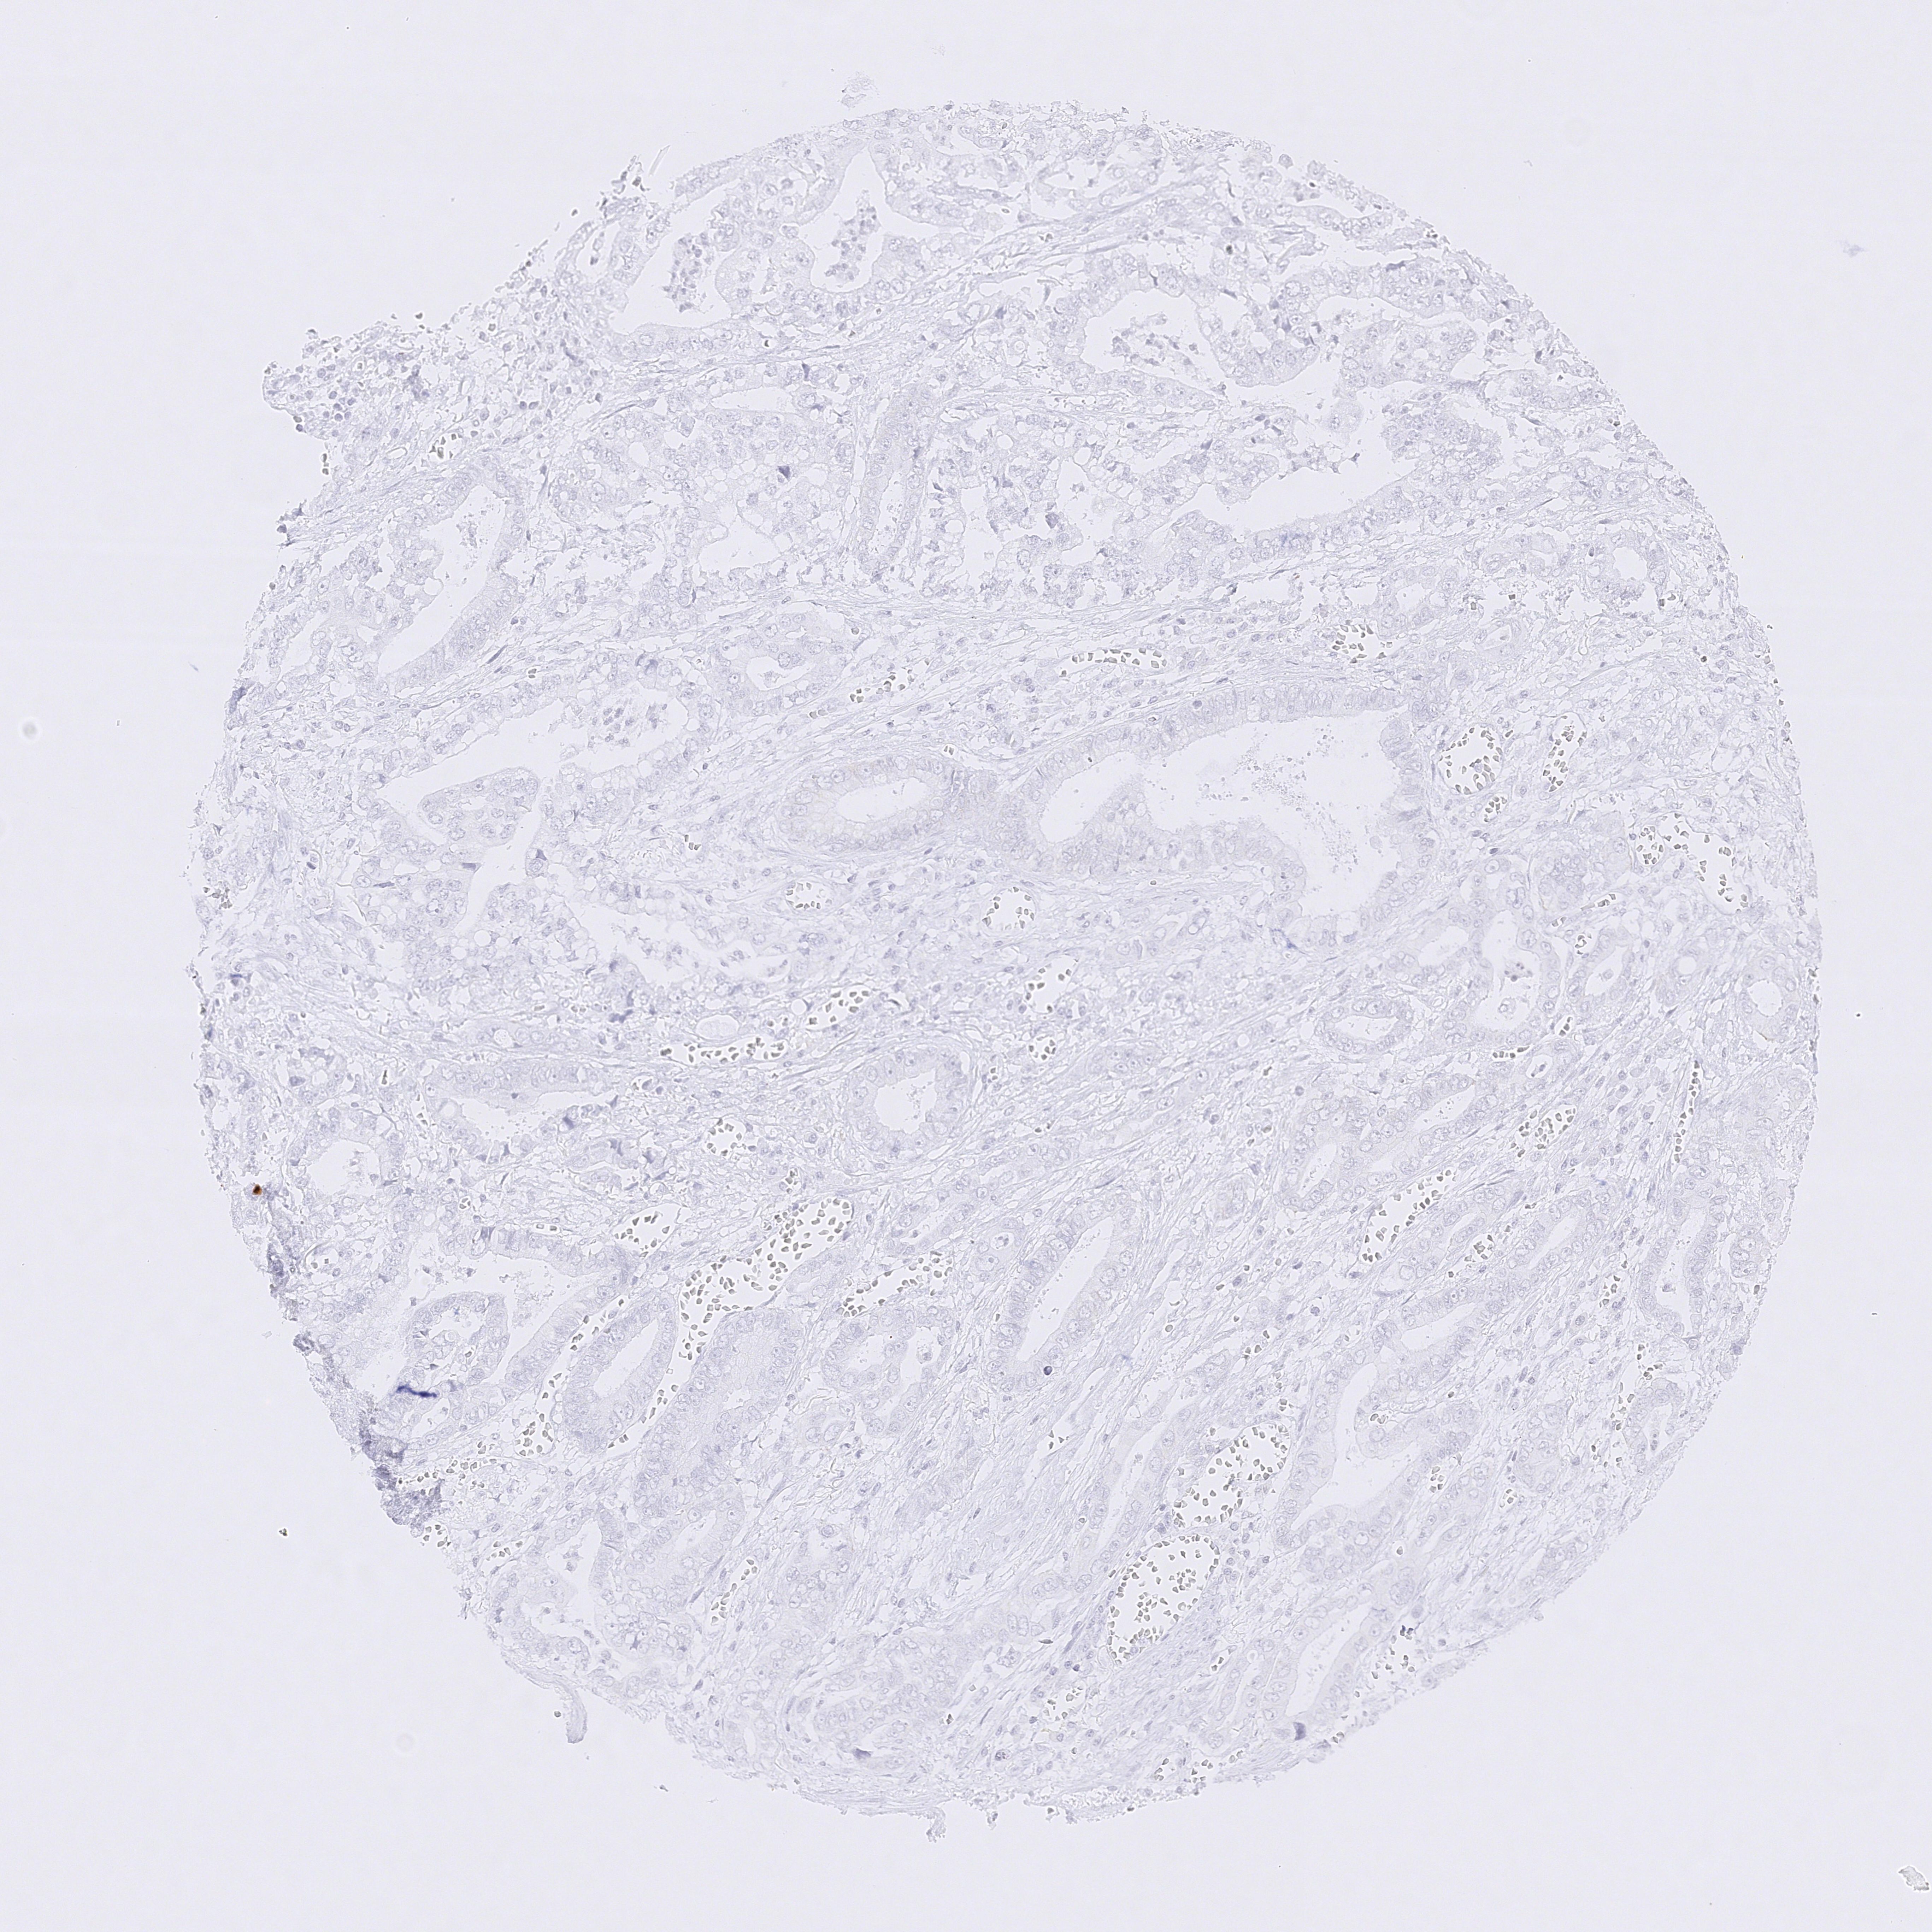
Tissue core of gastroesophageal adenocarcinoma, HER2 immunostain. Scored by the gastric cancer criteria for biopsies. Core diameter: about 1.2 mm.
Score 0, which is negative.